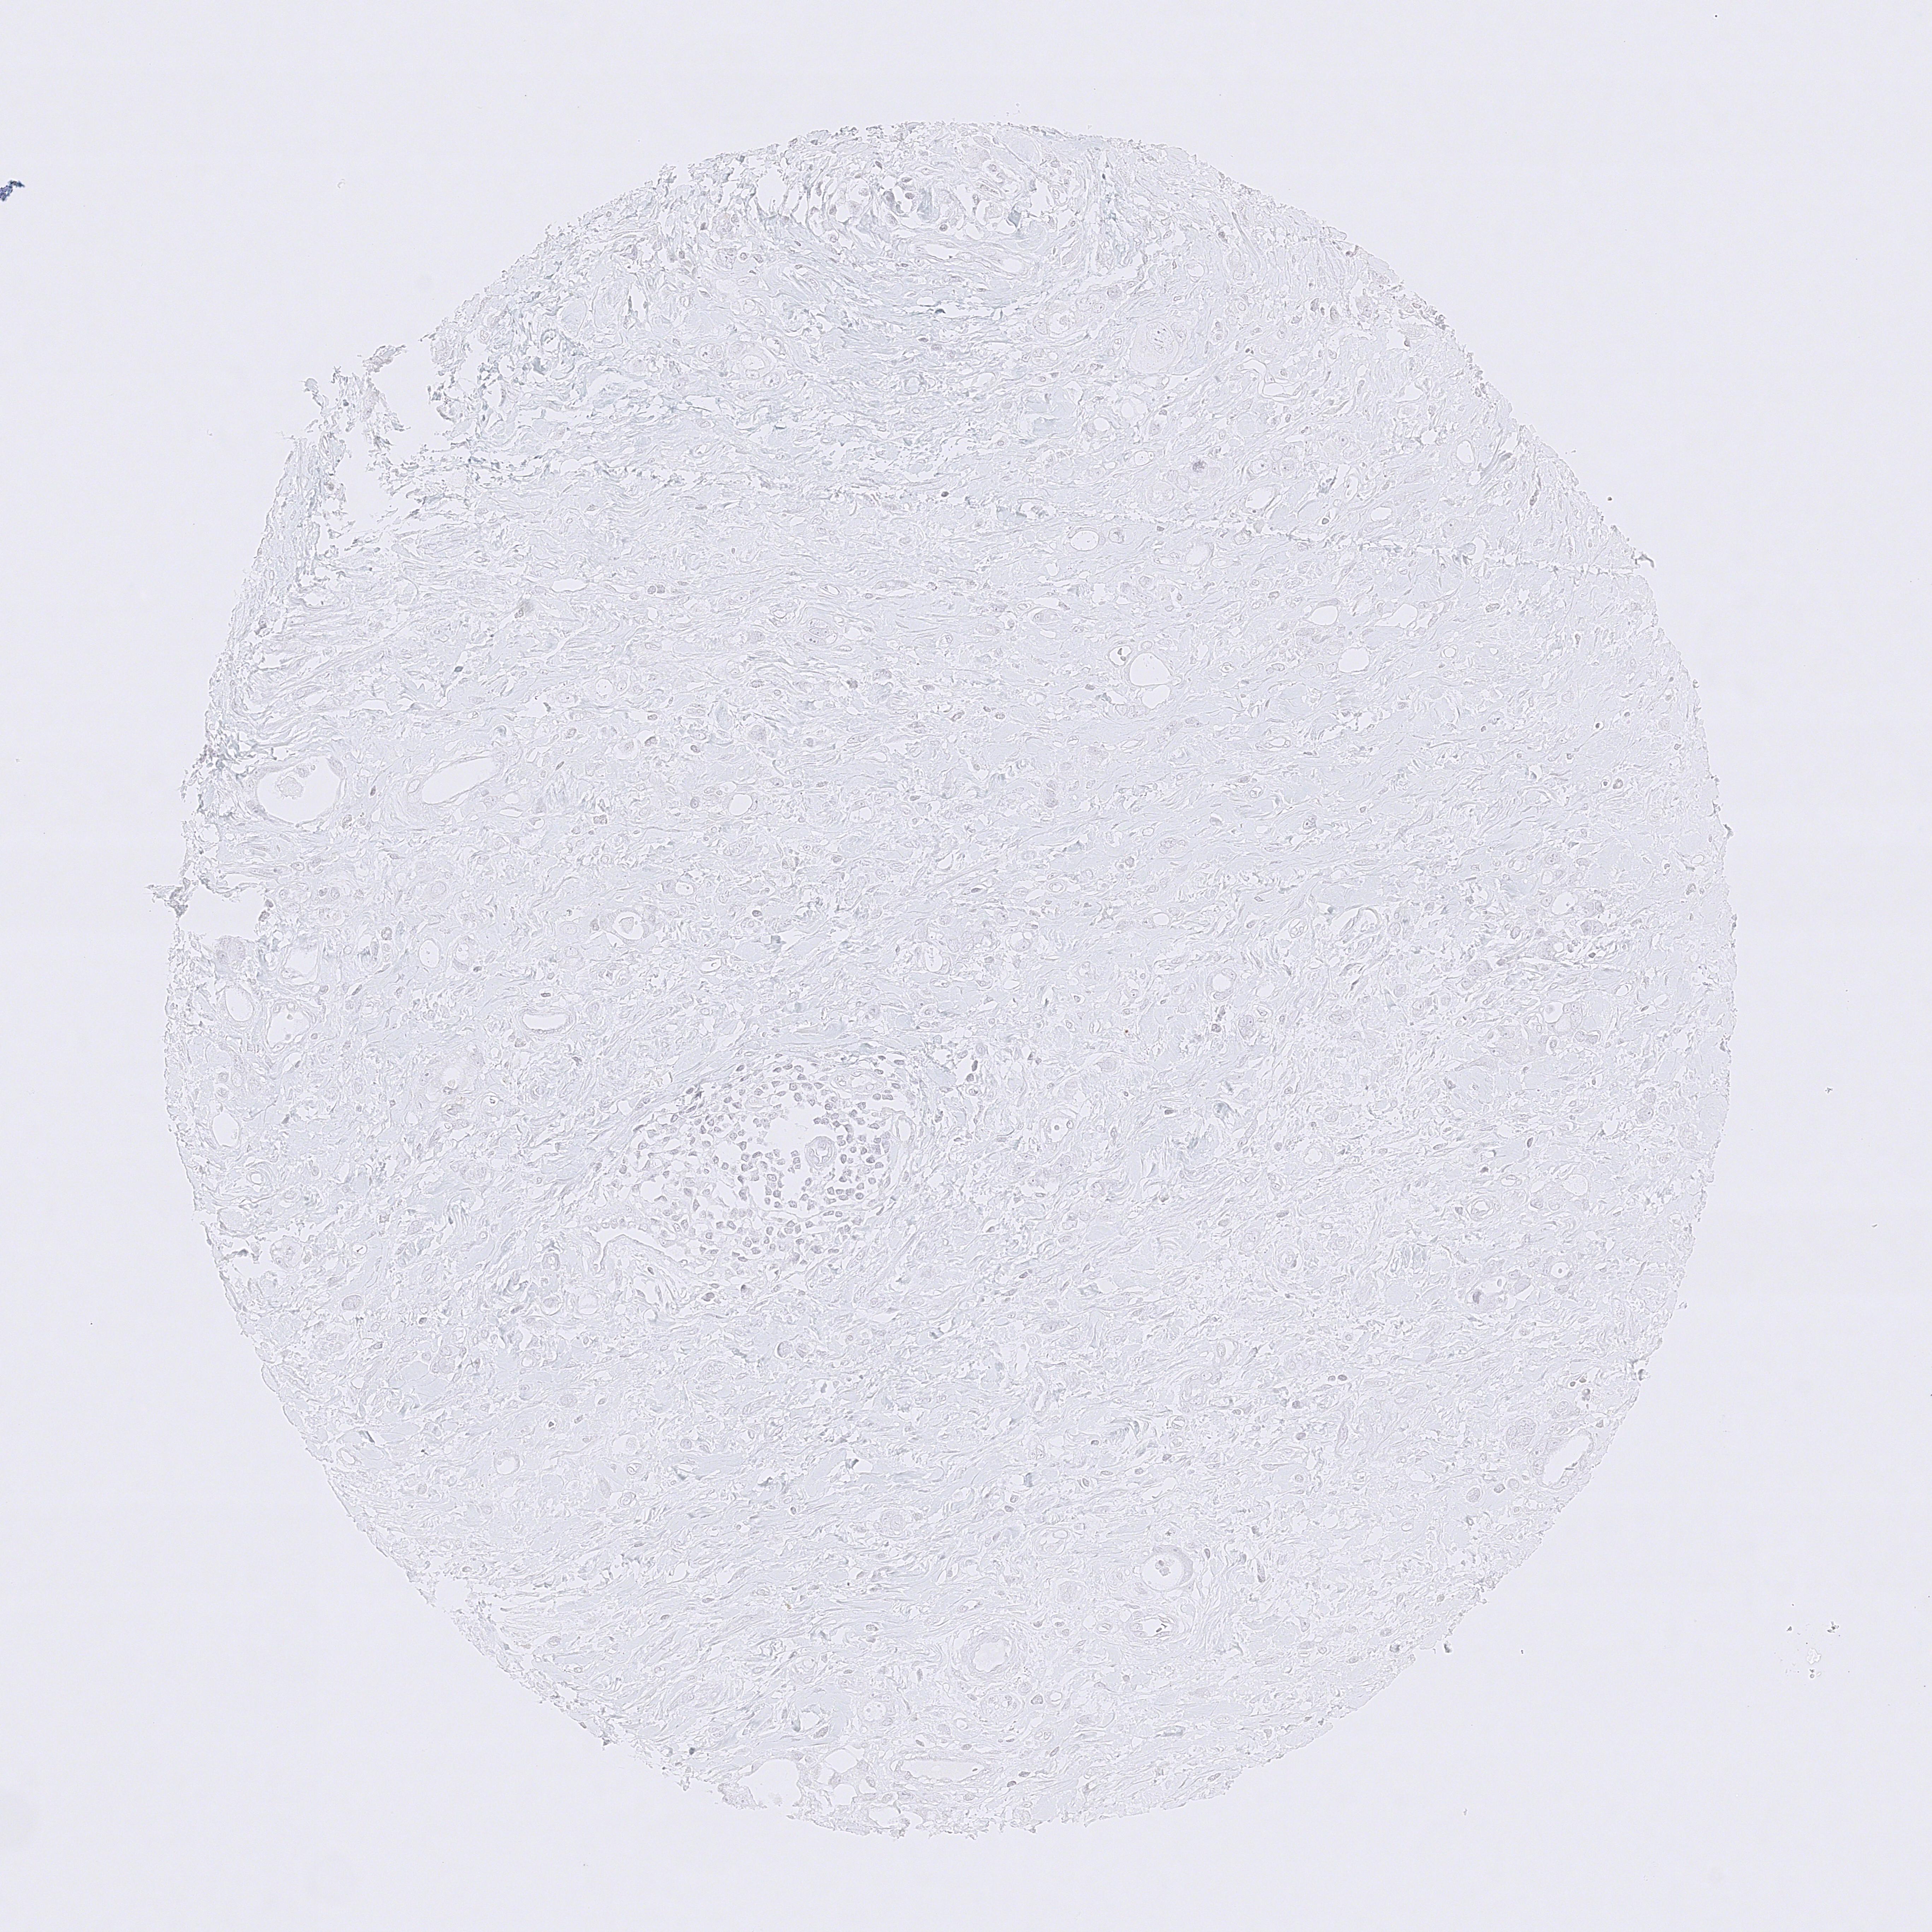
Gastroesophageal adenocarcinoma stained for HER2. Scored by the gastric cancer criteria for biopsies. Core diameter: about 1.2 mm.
HER2 score: 0, negative. This score means no group of 5 or more tumor cells with membrane staining.